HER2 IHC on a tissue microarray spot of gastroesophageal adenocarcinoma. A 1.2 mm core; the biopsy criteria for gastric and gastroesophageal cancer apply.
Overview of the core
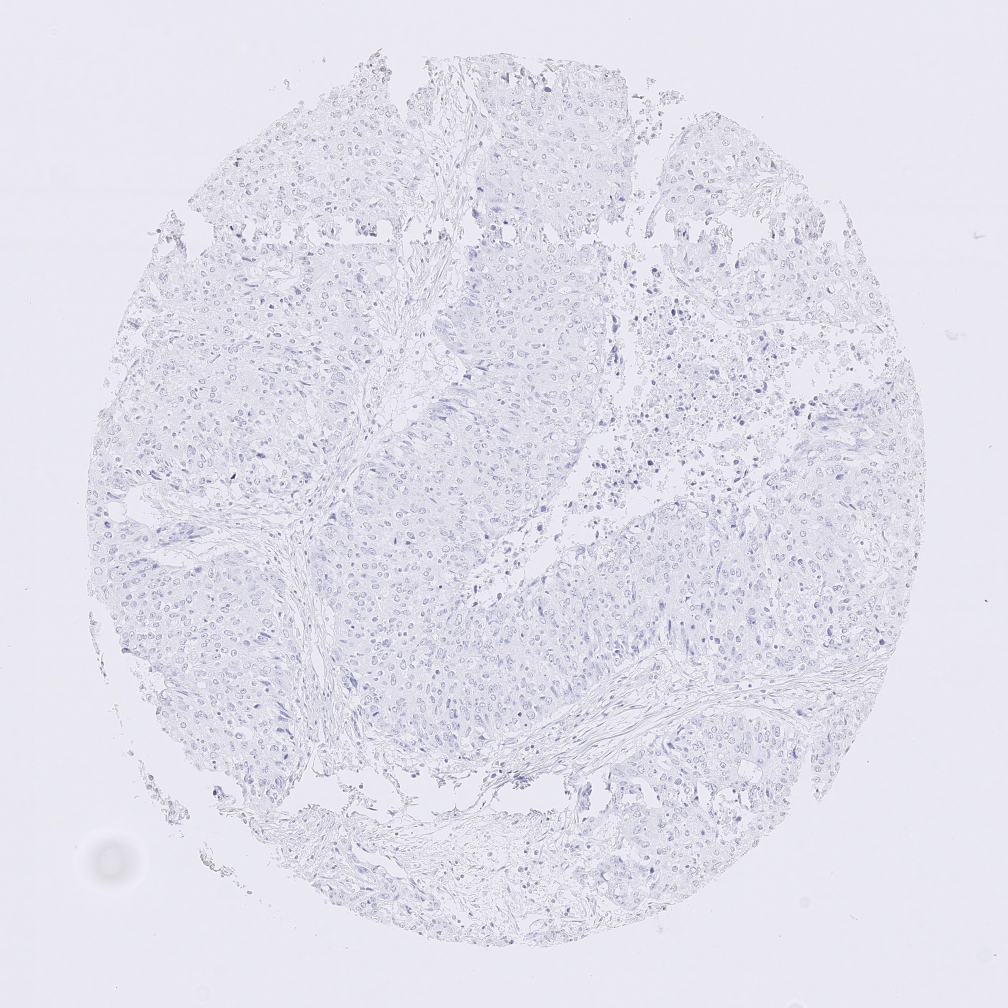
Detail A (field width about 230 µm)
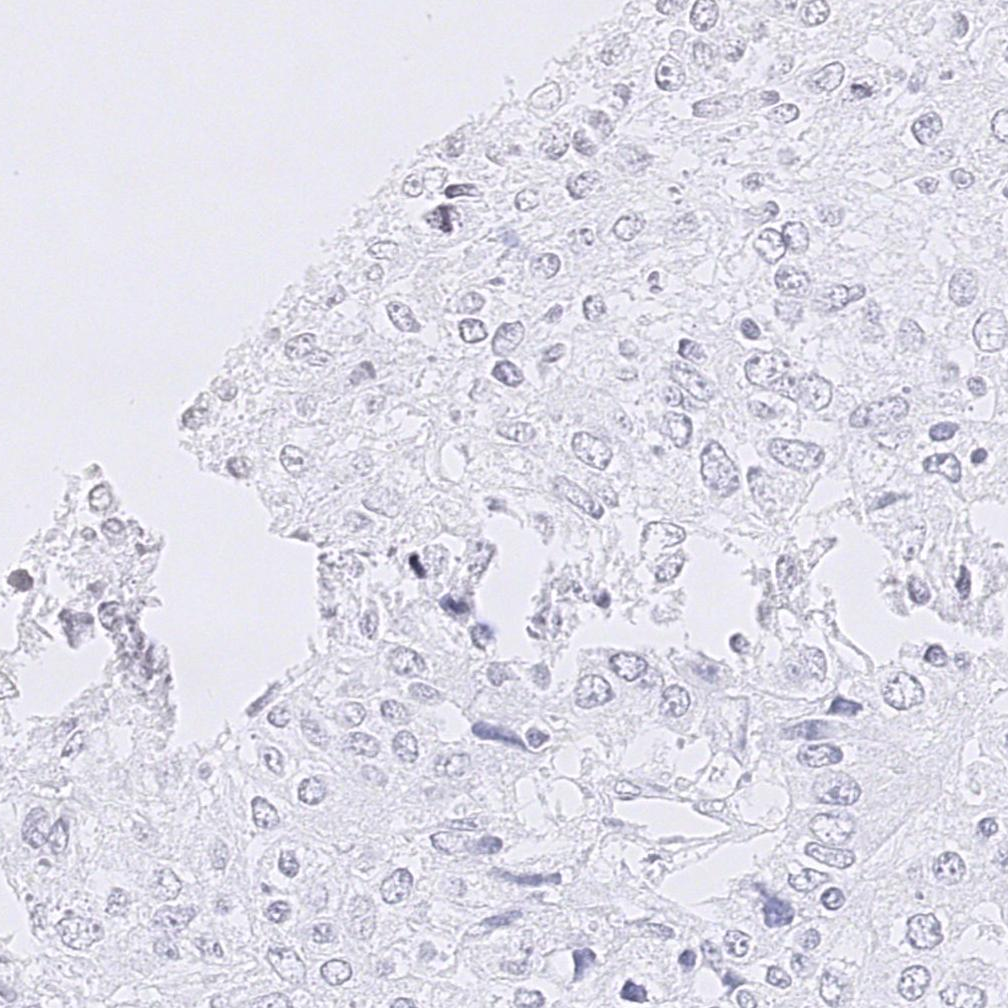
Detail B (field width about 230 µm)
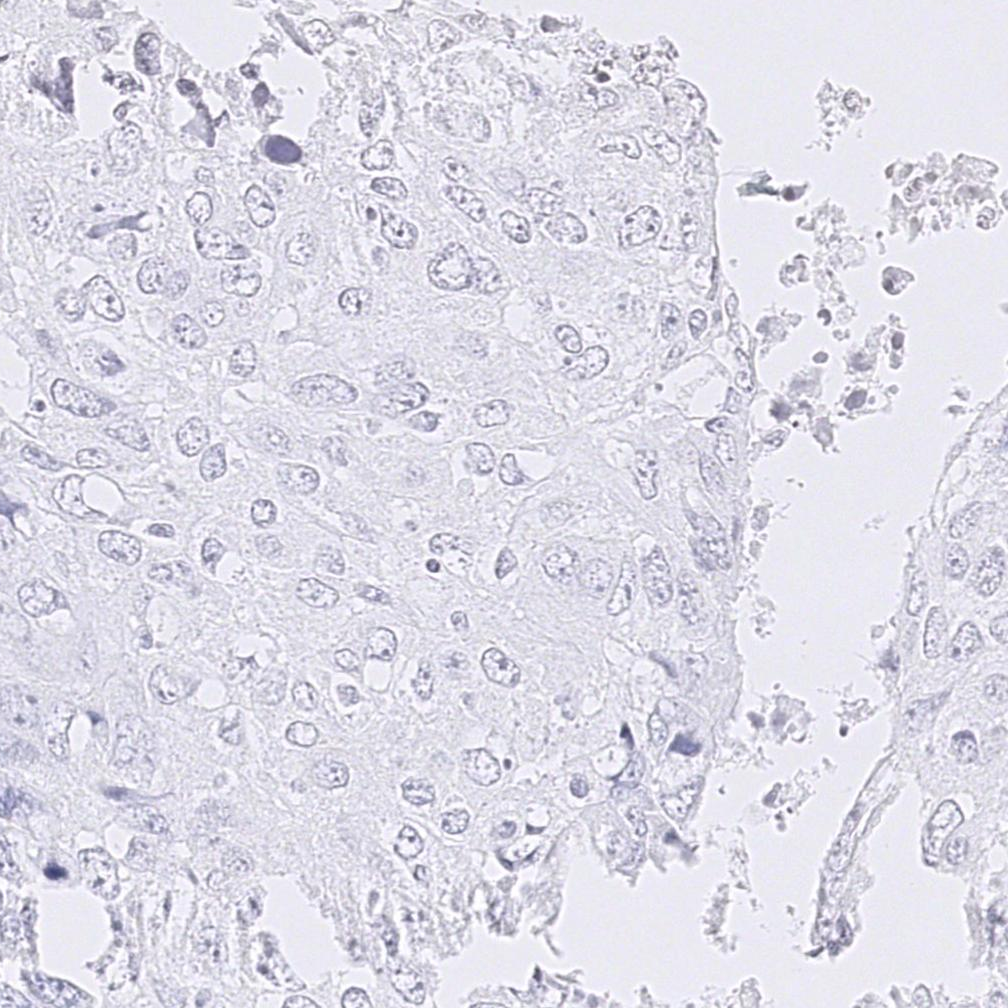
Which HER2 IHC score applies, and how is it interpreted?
HER2 score 0, negative.